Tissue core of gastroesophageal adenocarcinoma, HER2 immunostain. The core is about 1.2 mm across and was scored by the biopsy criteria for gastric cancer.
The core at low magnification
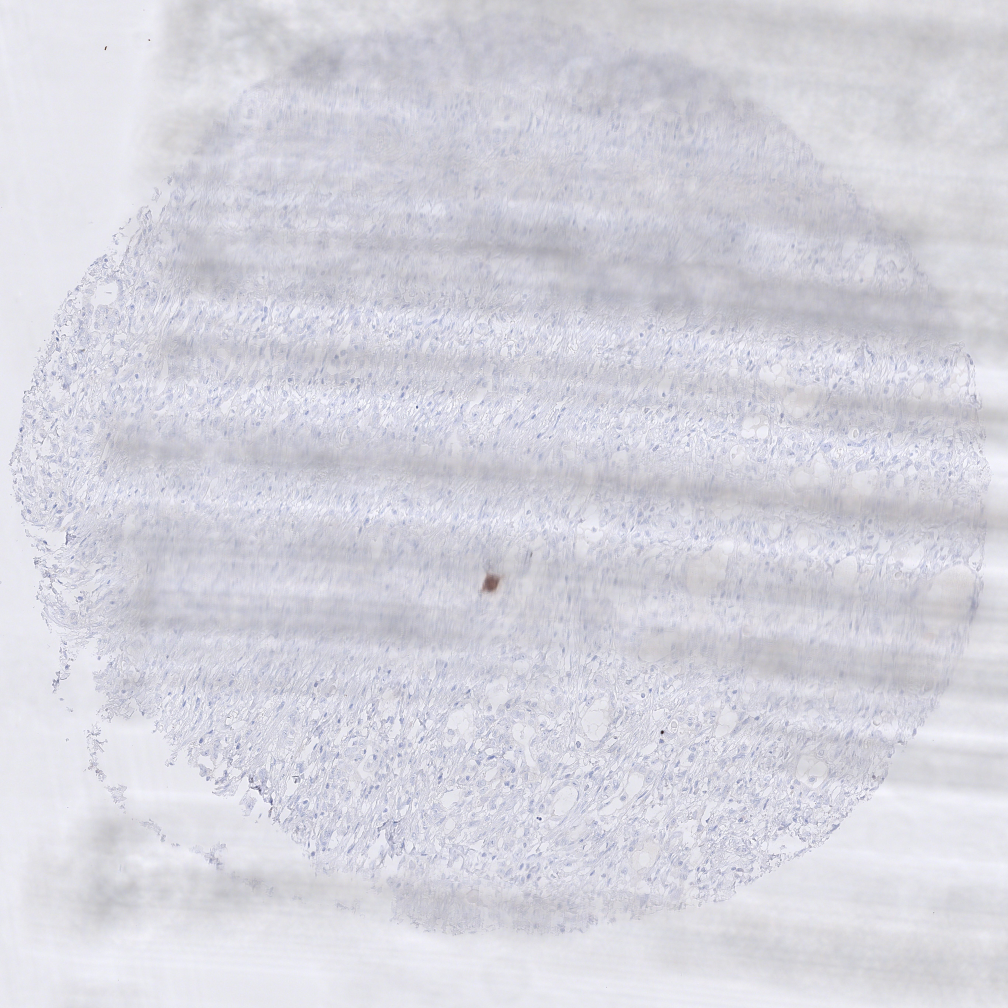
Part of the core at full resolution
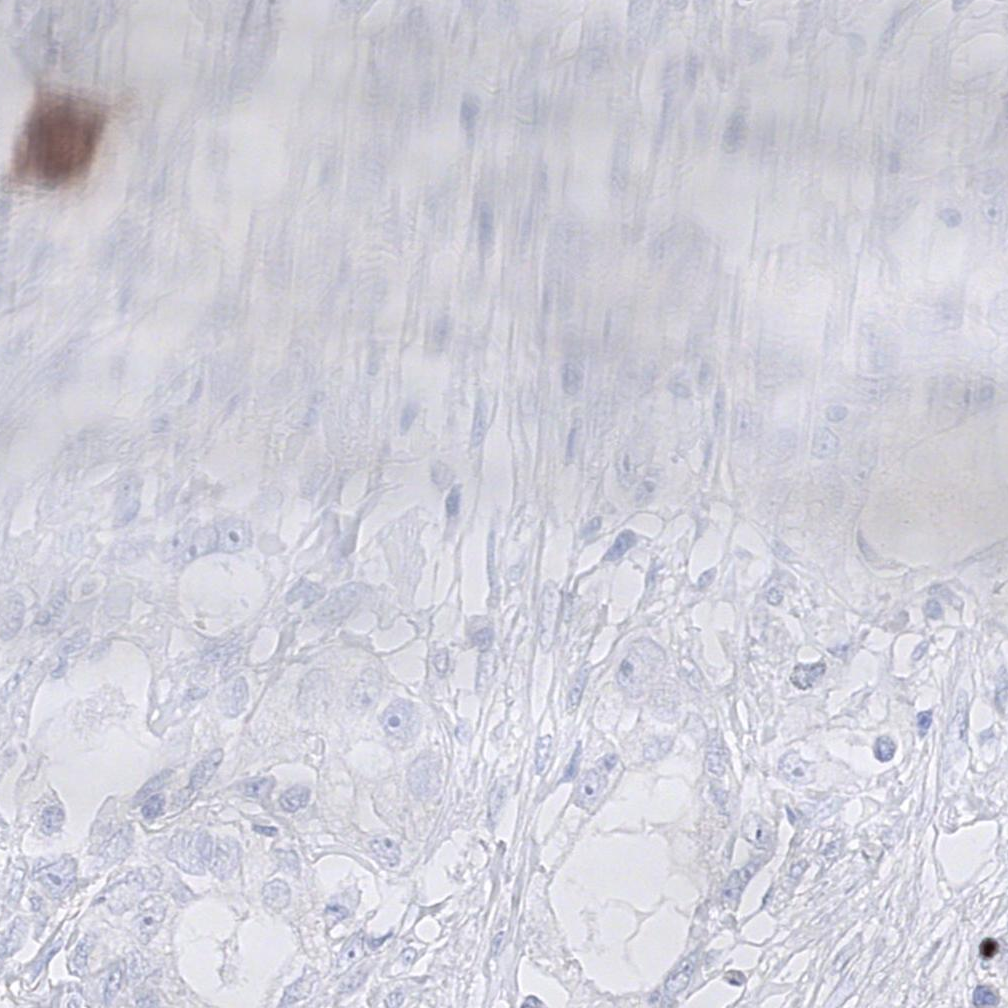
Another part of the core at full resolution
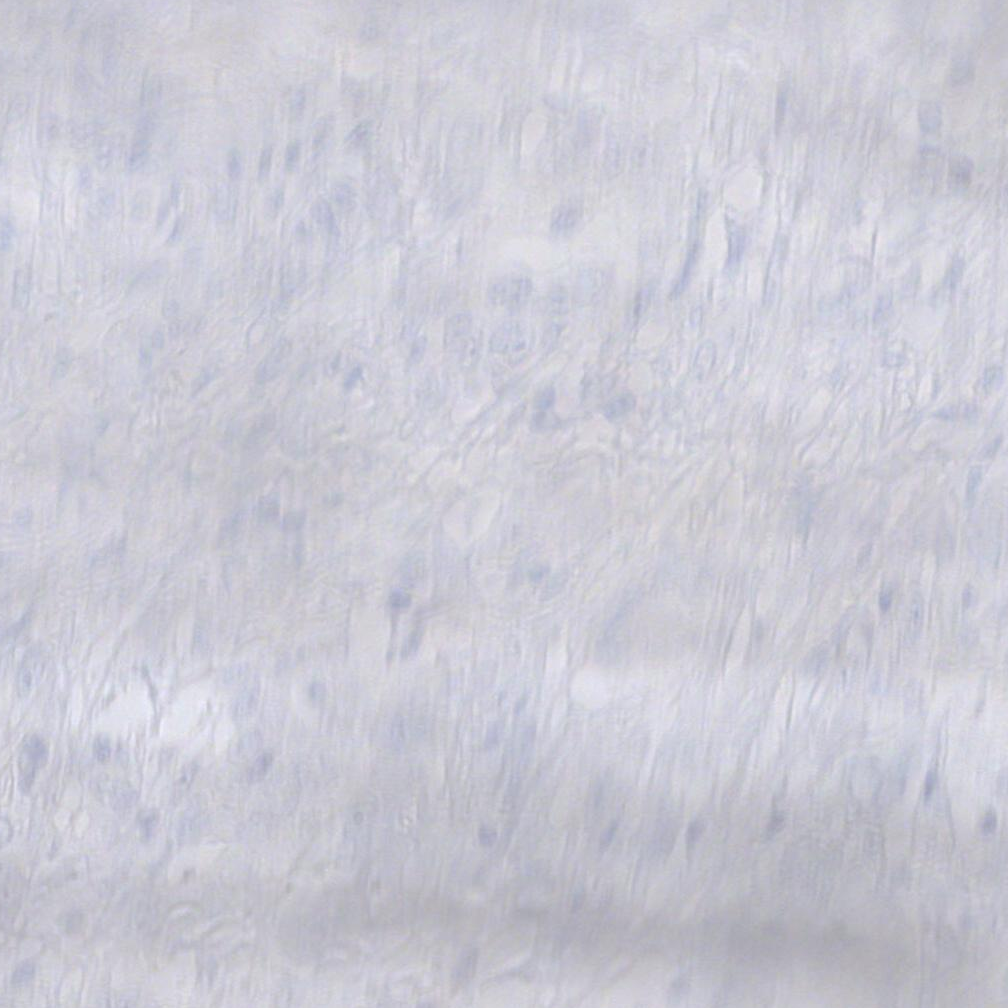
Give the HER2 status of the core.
This core's HER2 status is negative.